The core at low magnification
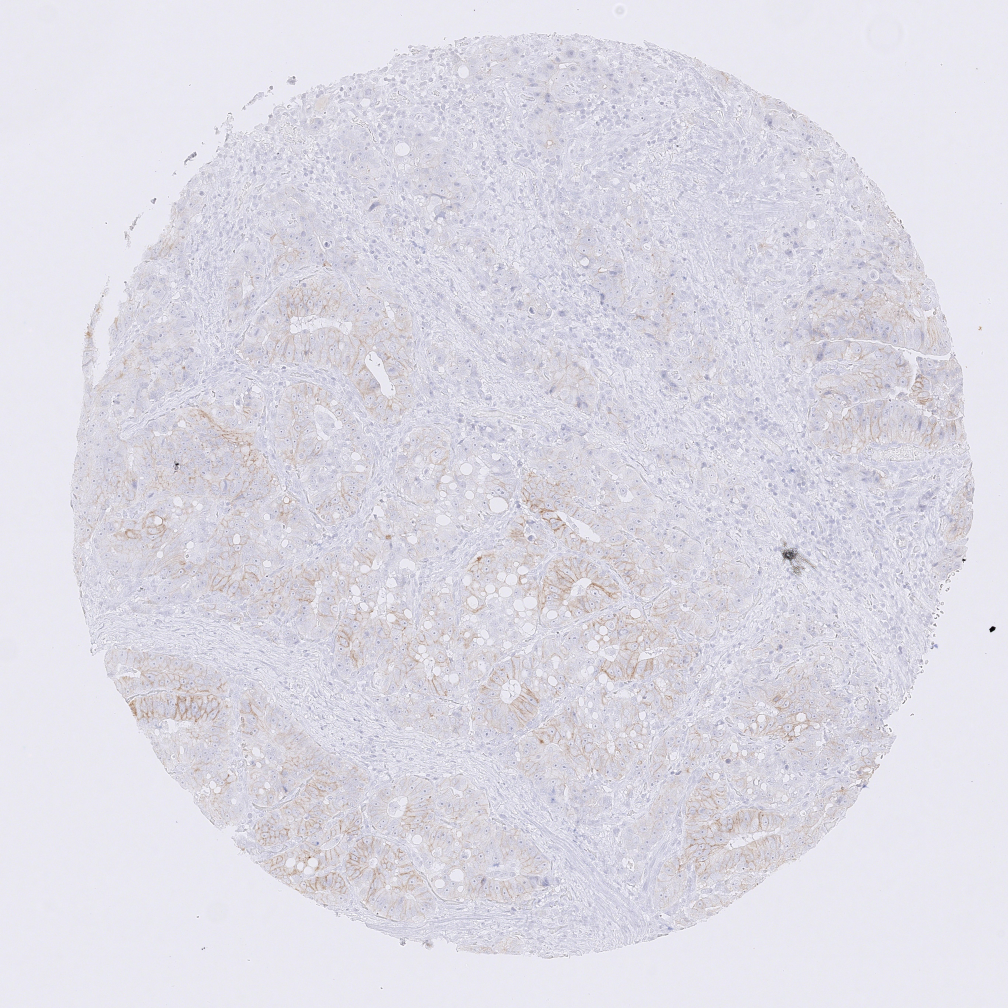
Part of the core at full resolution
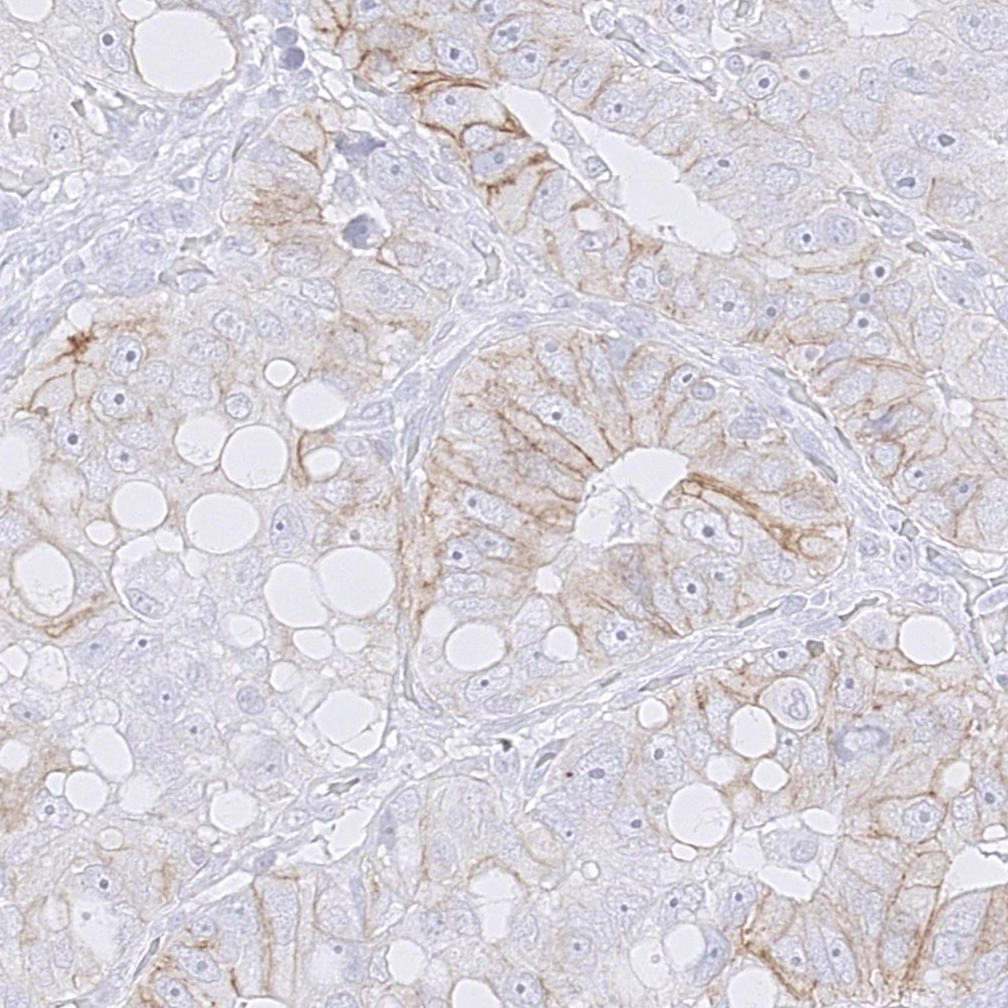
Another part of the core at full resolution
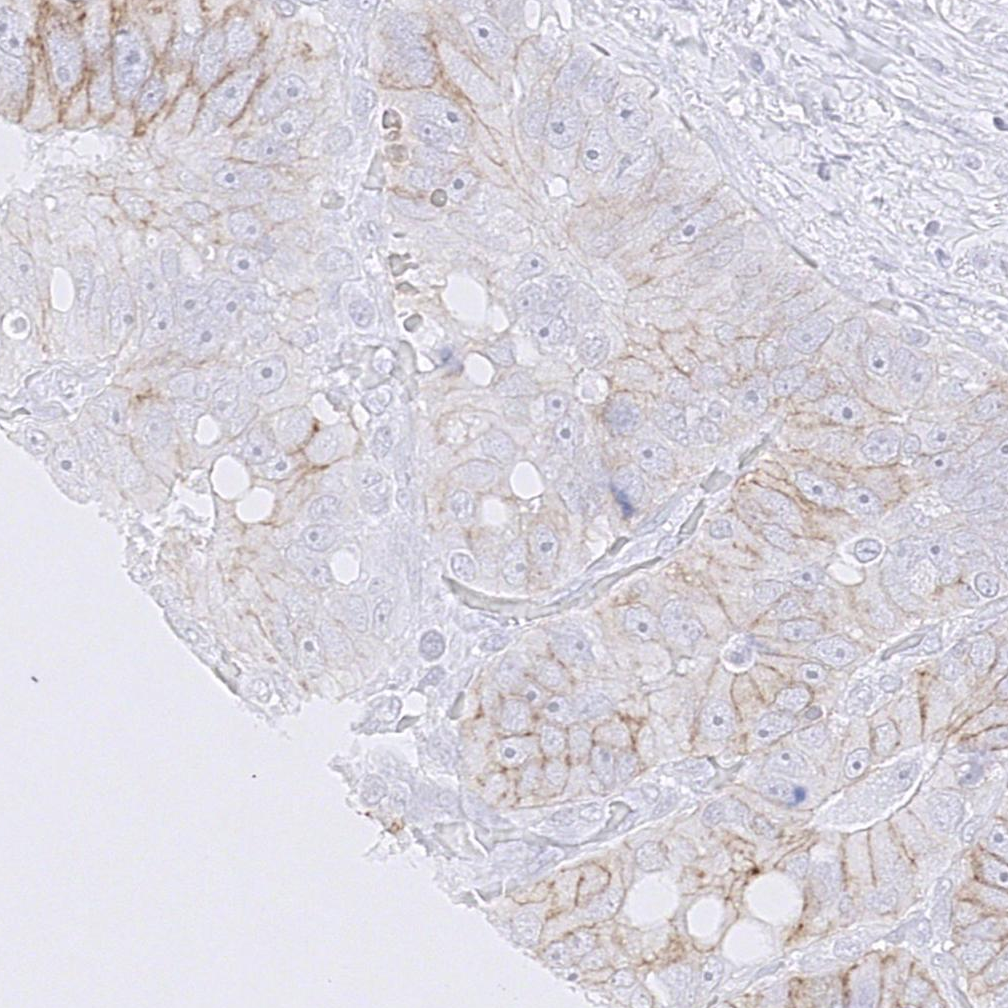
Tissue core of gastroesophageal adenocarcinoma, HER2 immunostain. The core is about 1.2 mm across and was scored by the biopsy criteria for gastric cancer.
HER2 IHC score: 2+
Interpretation: equivocal
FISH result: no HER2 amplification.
Final HER2 status: negative.